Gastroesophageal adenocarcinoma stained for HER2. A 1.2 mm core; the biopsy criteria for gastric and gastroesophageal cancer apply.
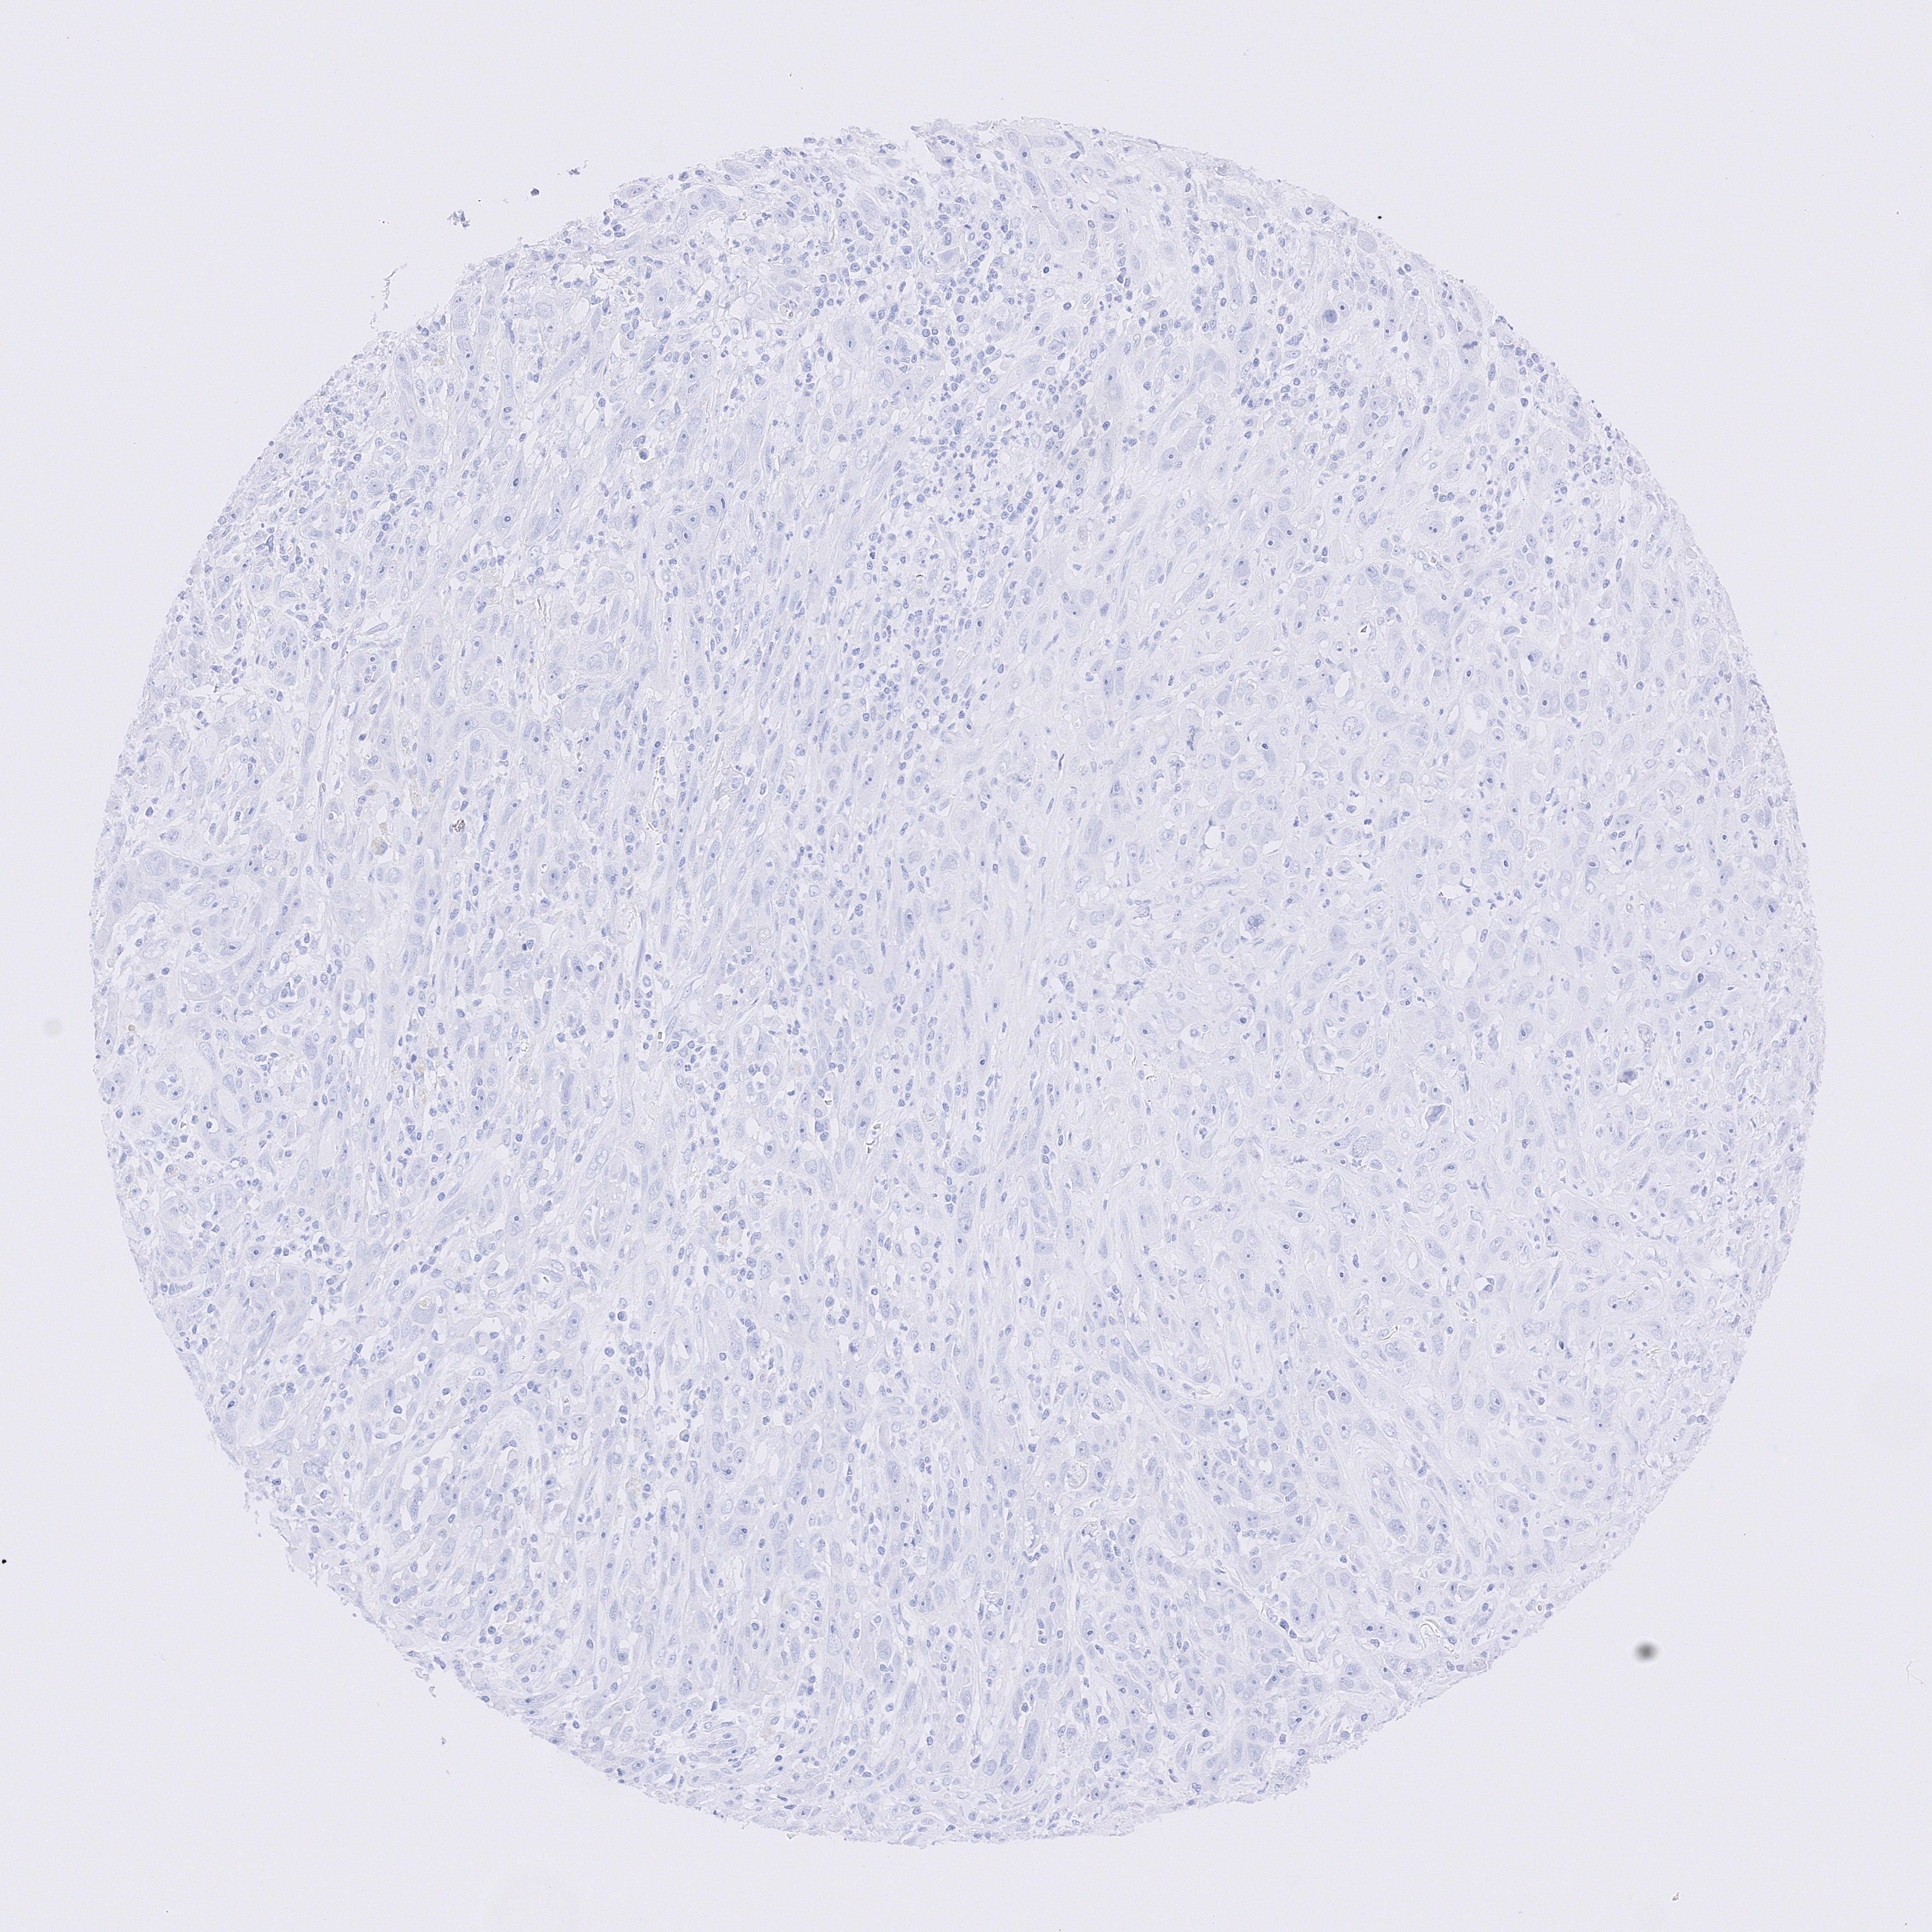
HER2 score: 0, negative. This score means no group of 5 or more tumor cells with membrane staining.